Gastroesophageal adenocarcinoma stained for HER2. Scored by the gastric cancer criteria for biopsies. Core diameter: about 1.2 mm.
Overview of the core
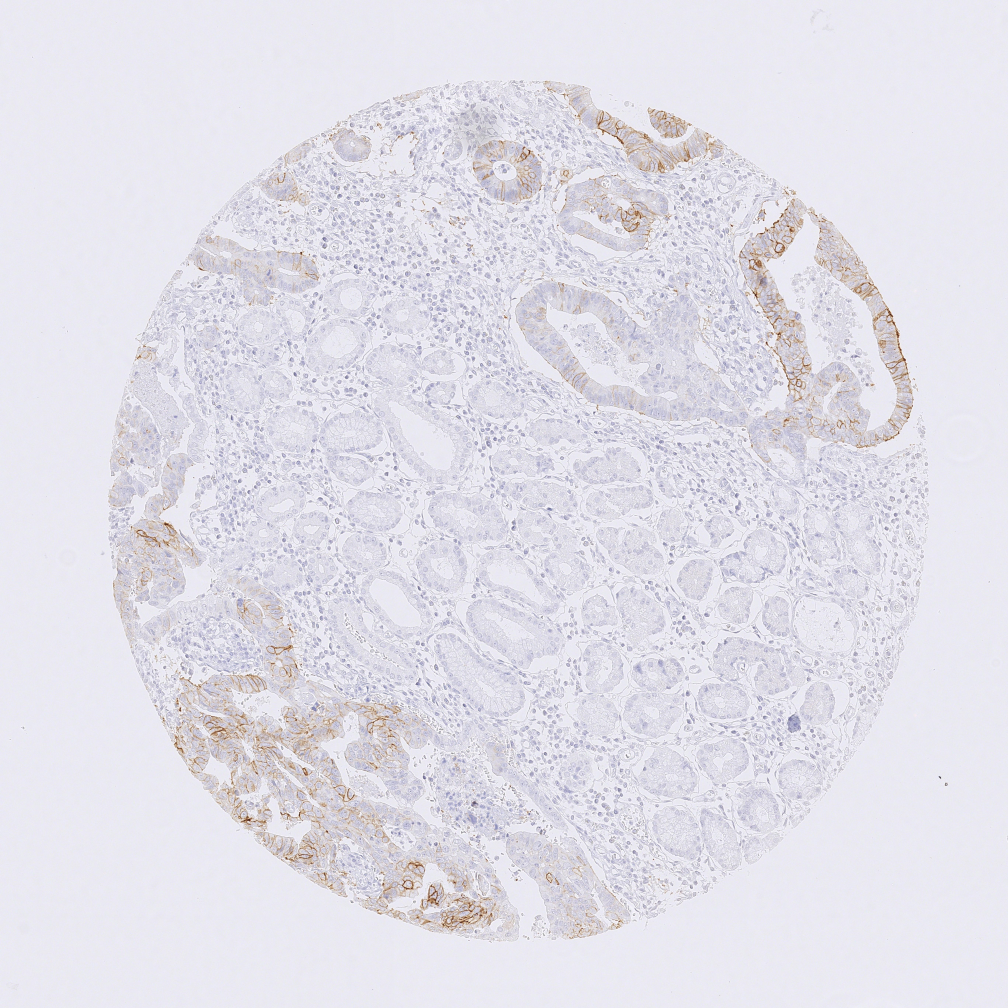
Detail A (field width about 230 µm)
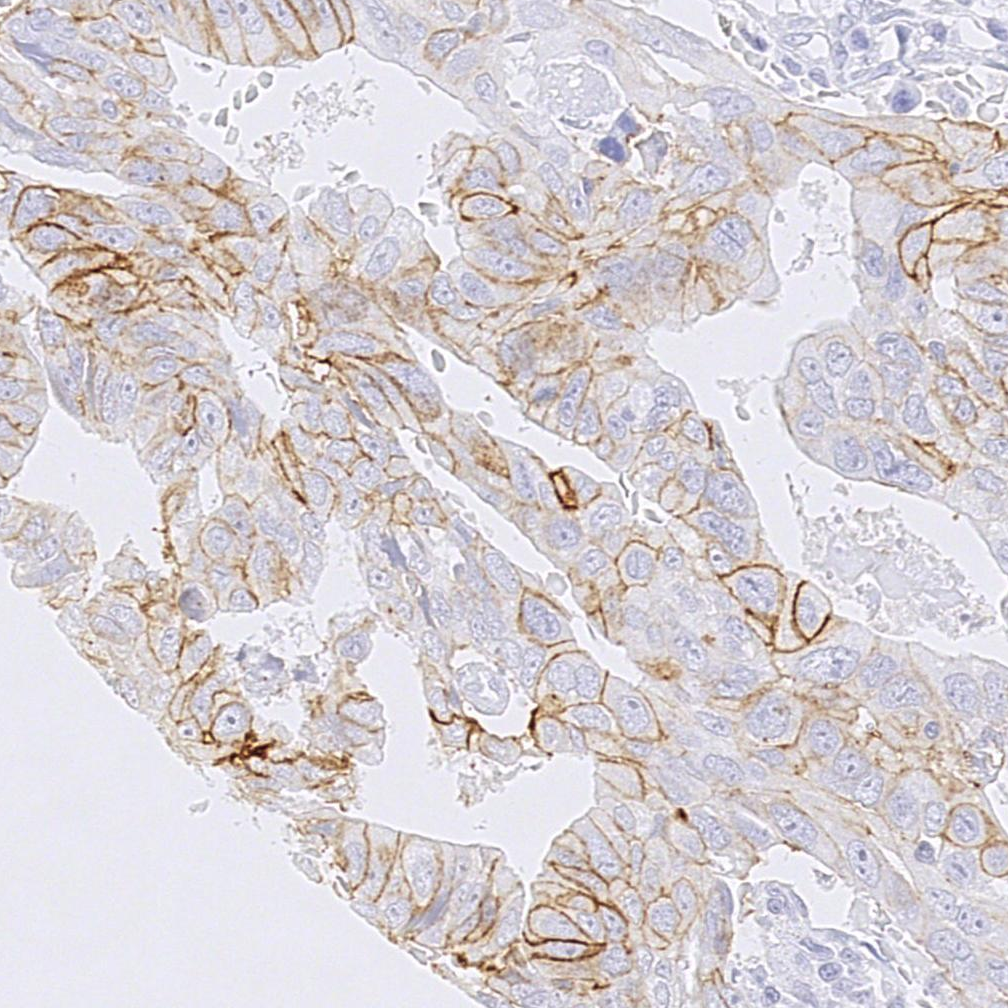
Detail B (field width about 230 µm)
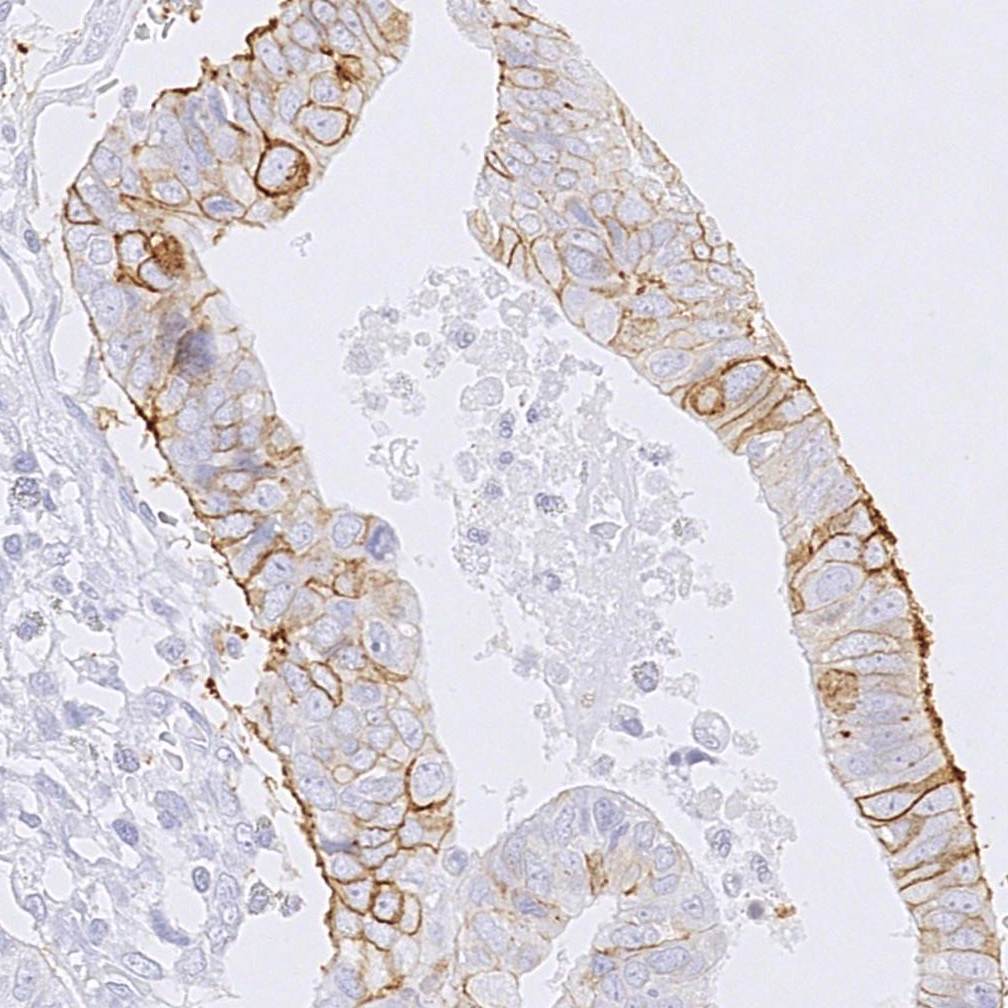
IHC score: 2+
Interpretation: equivocal. In situ hybridization is needed.
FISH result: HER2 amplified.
Final HER2 status: positive.